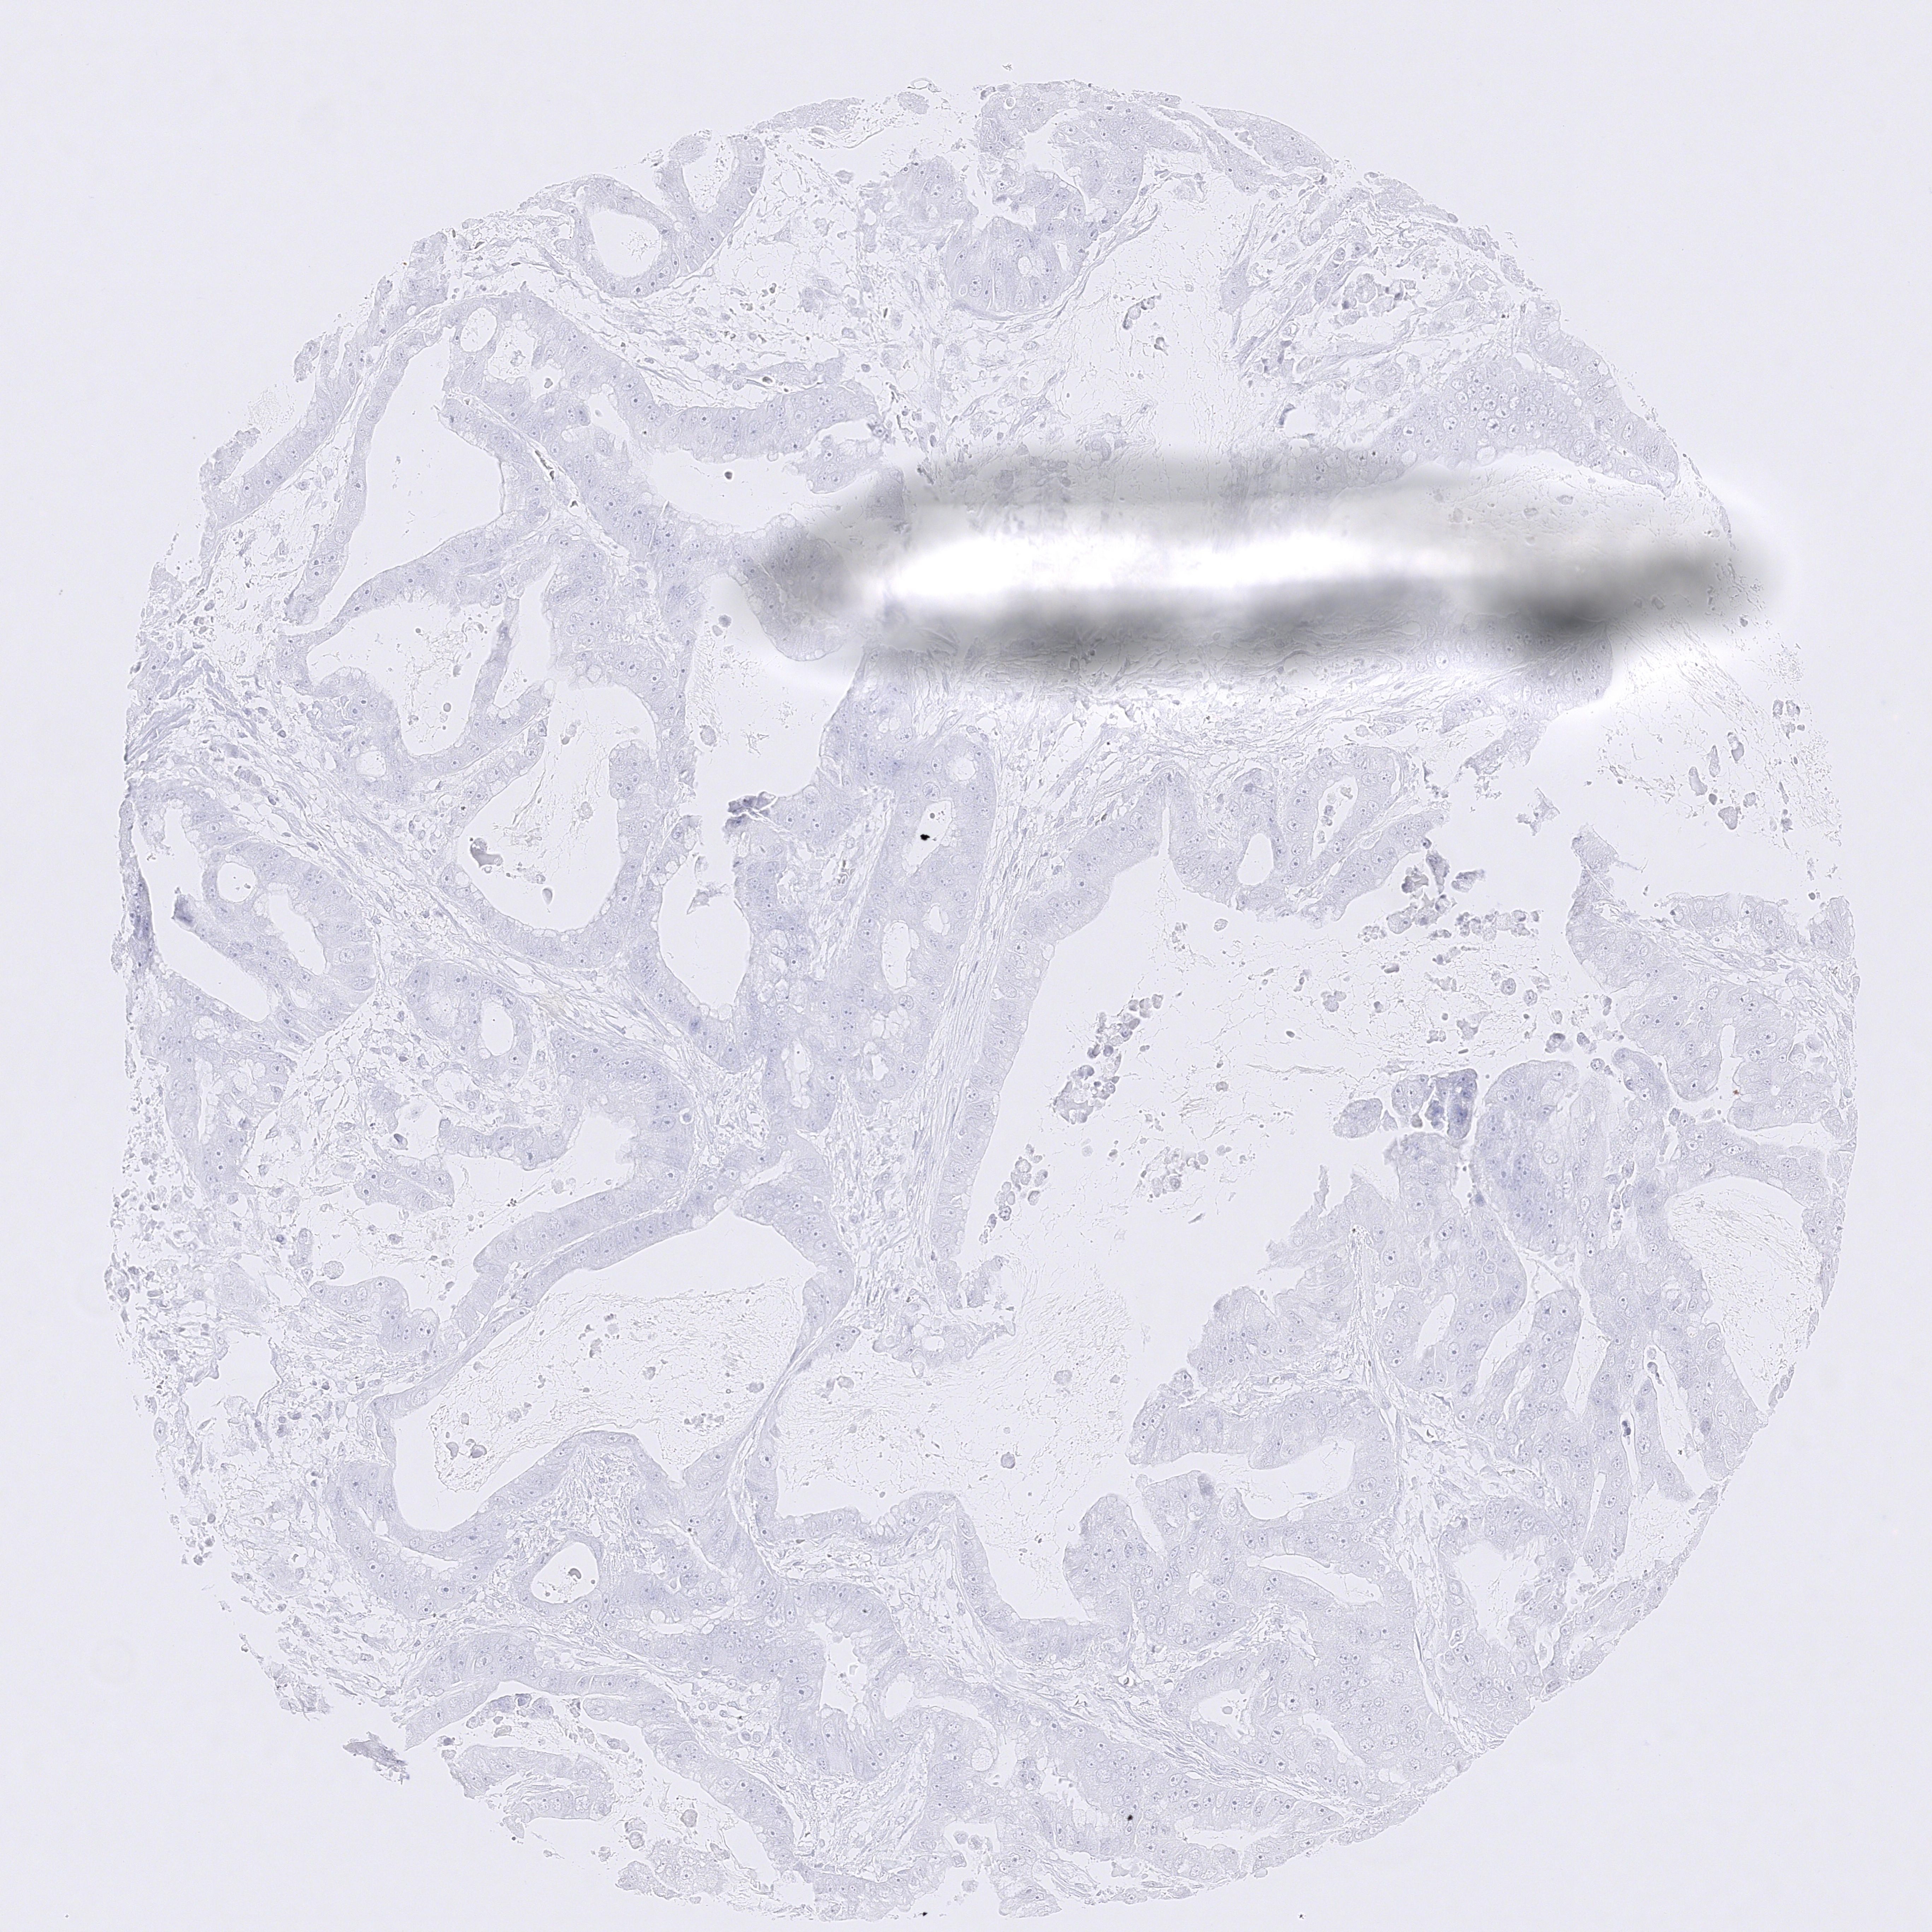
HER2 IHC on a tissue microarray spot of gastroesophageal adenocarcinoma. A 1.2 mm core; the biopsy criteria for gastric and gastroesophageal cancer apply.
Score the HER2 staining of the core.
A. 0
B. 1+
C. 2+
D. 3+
A. 0